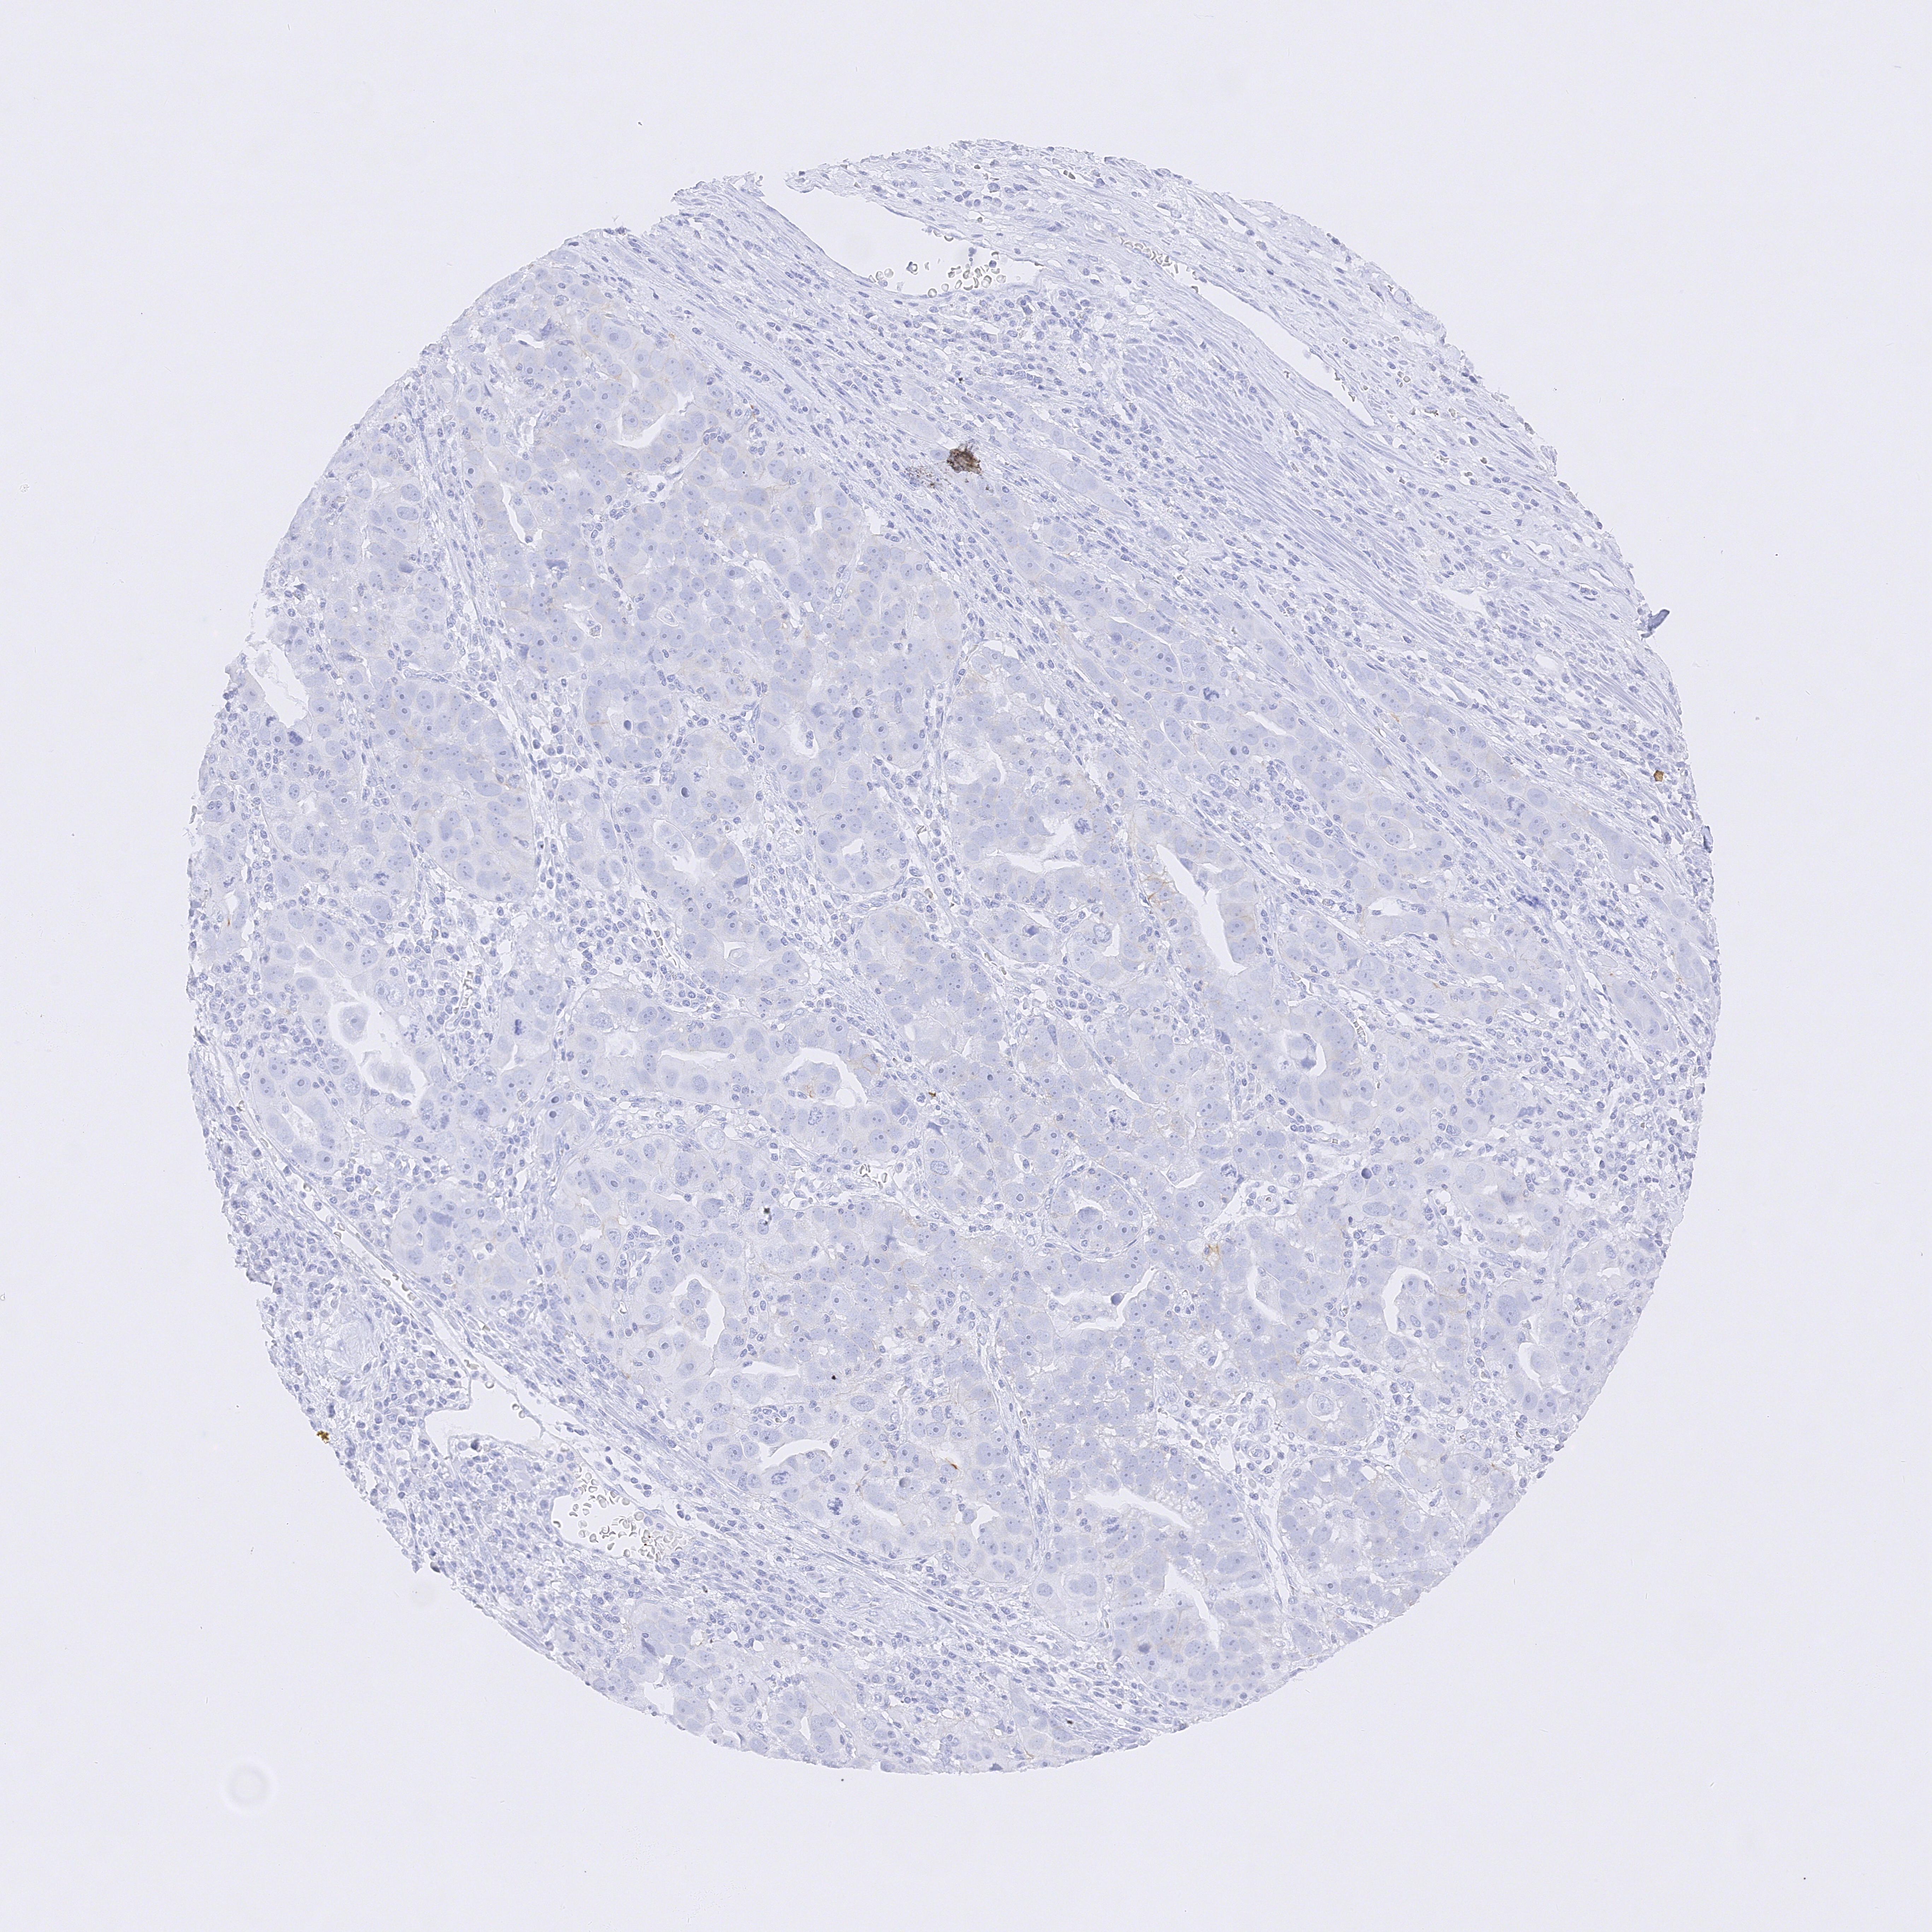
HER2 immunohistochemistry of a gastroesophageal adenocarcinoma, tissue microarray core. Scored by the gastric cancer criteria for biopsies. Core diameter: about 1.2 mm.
HER2 IHC score 0, negative.